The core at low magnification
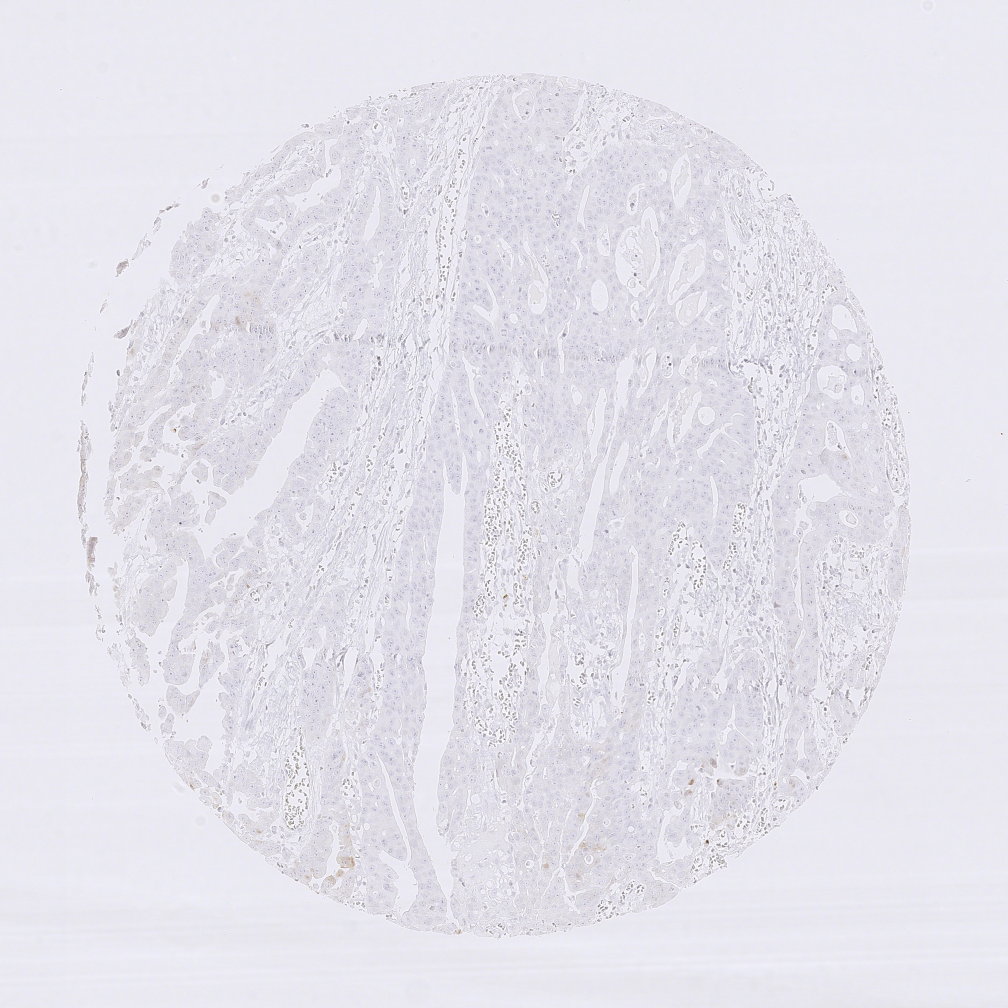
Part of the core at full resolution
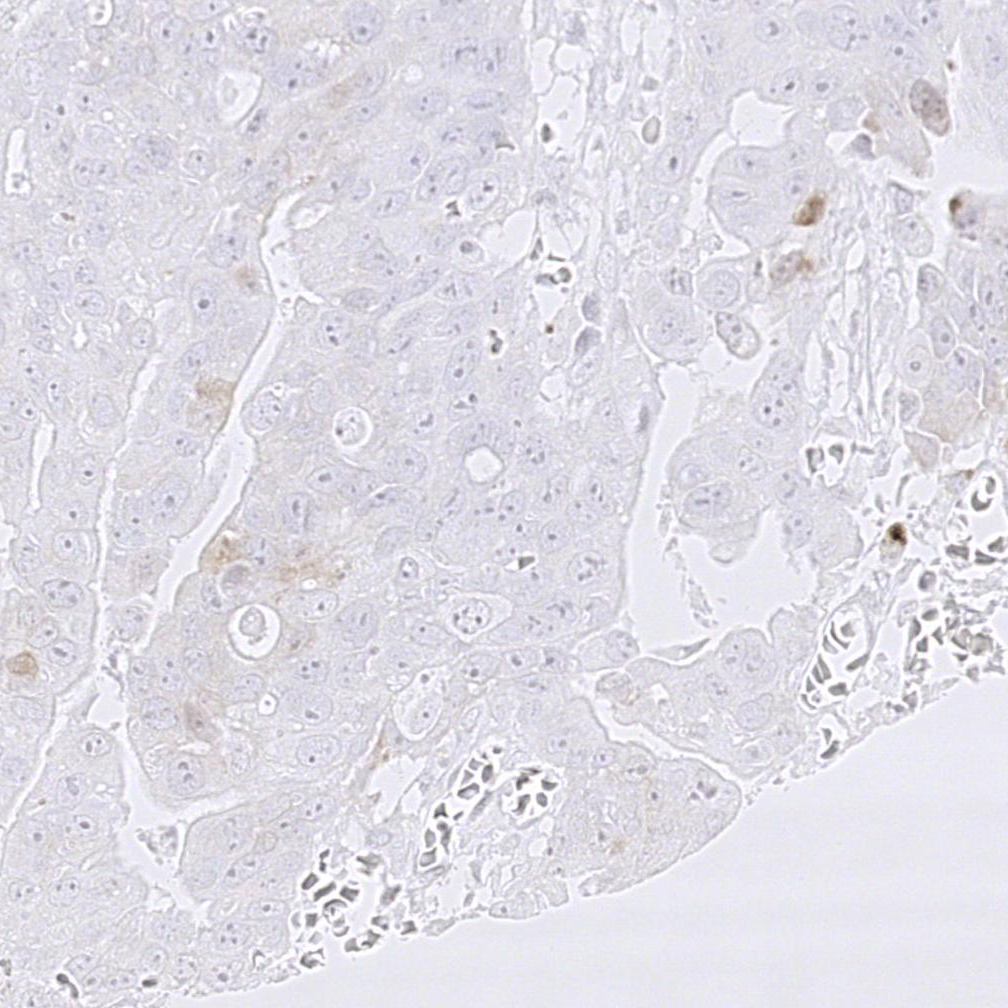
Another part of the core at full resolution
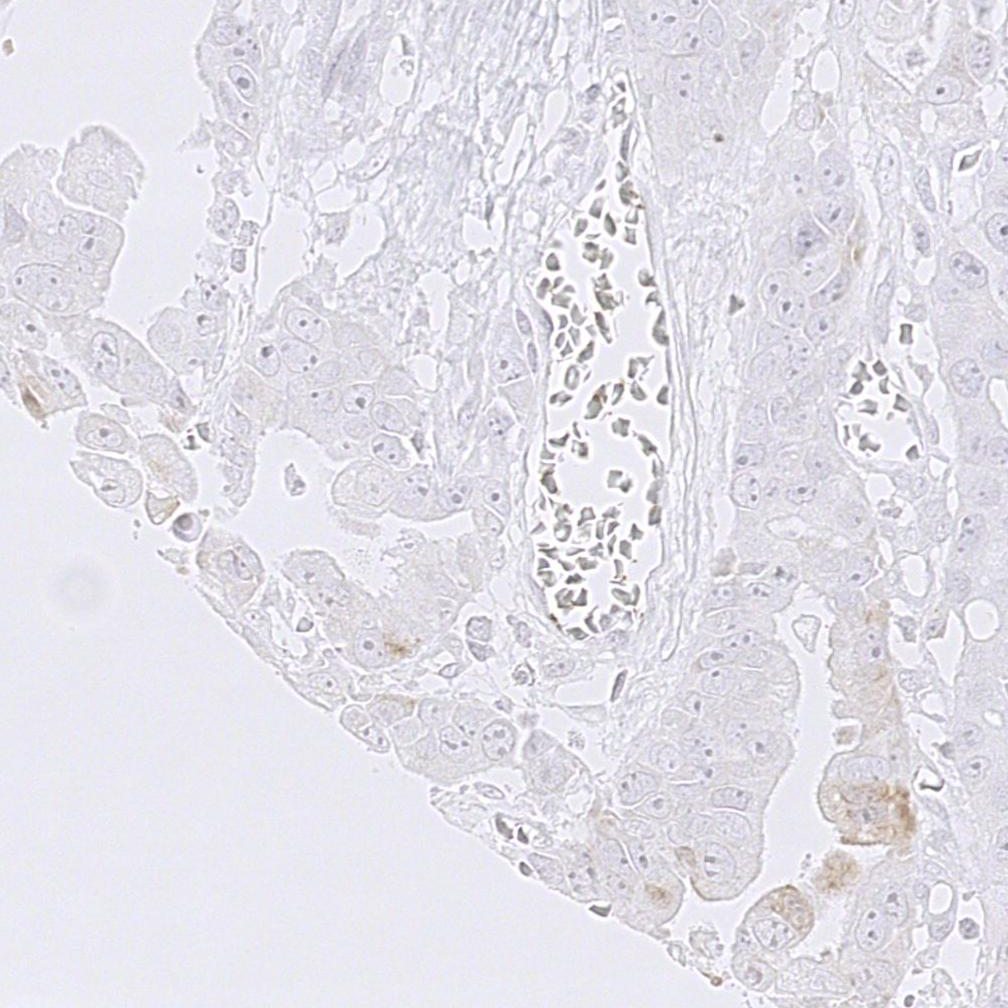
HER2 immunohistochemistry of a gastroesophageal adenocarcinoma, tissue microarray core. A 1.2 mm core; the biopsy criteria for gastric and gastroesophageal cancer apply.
HER2 IHC score: 0
Interpretation: negative